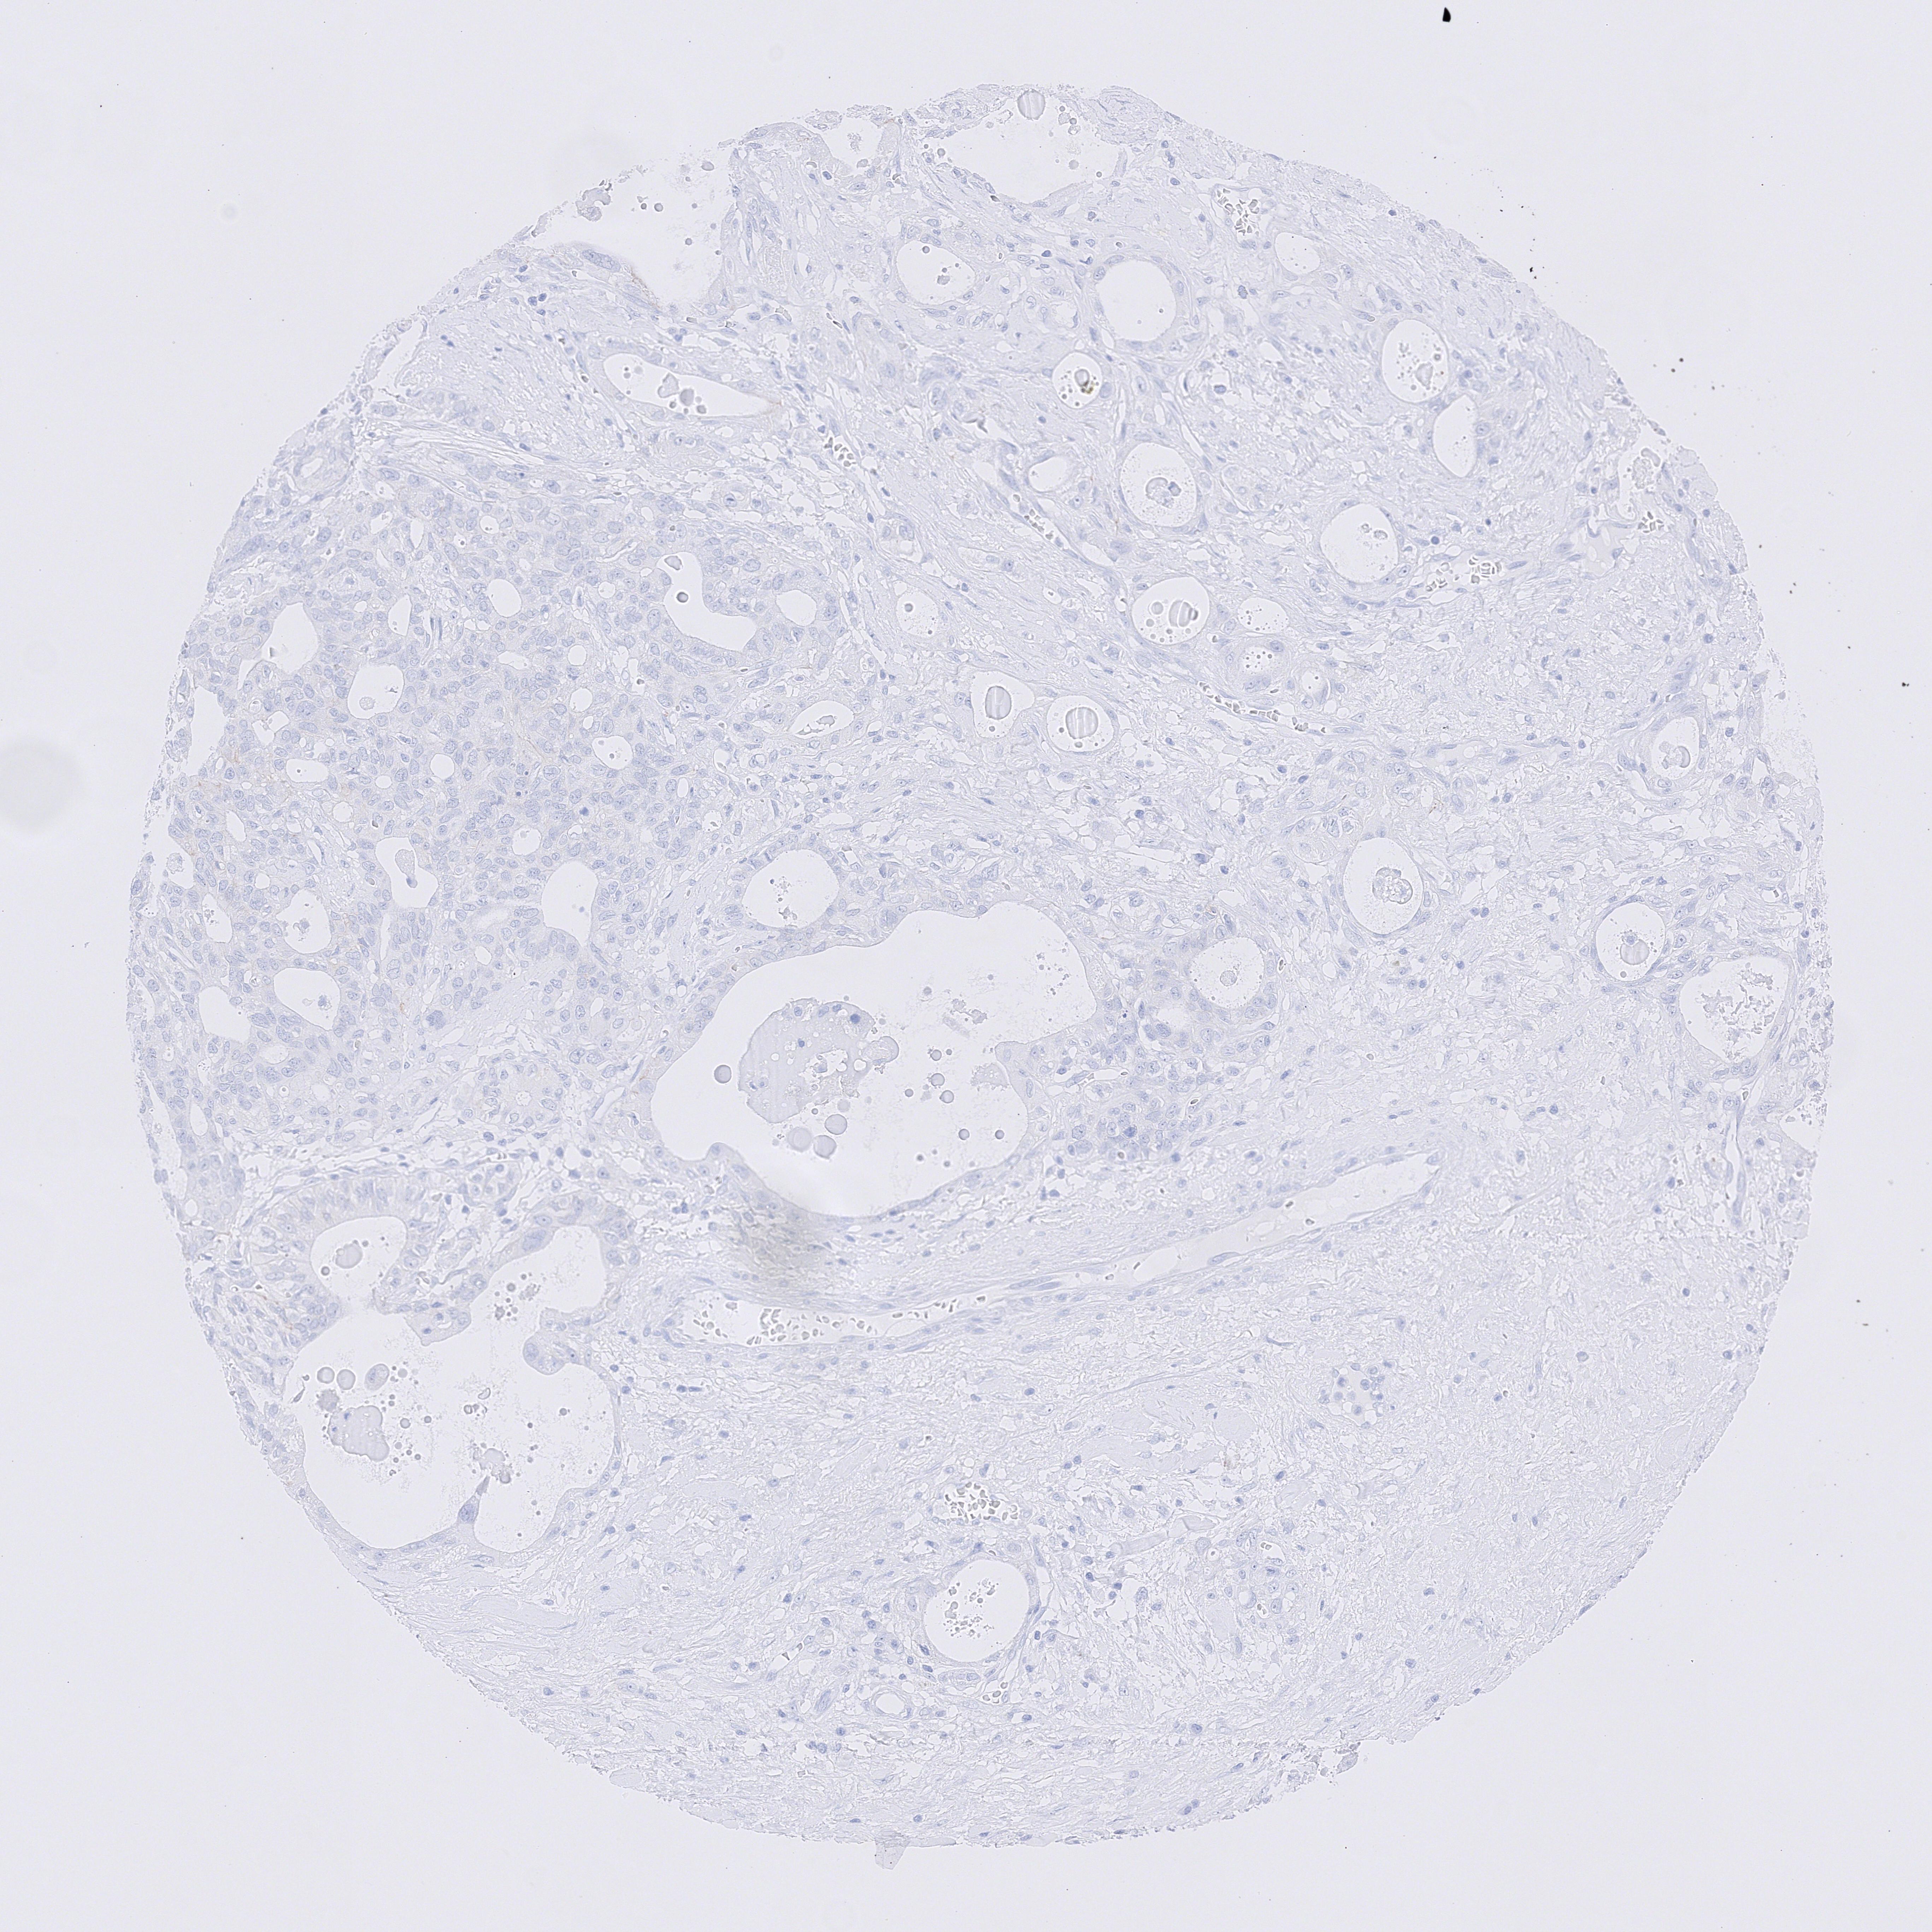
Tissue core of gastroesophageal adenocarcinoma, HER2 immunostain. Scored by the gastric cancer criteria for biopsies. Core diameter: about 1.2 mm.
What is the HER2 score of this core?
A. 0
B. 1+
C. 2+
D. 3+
A. 0